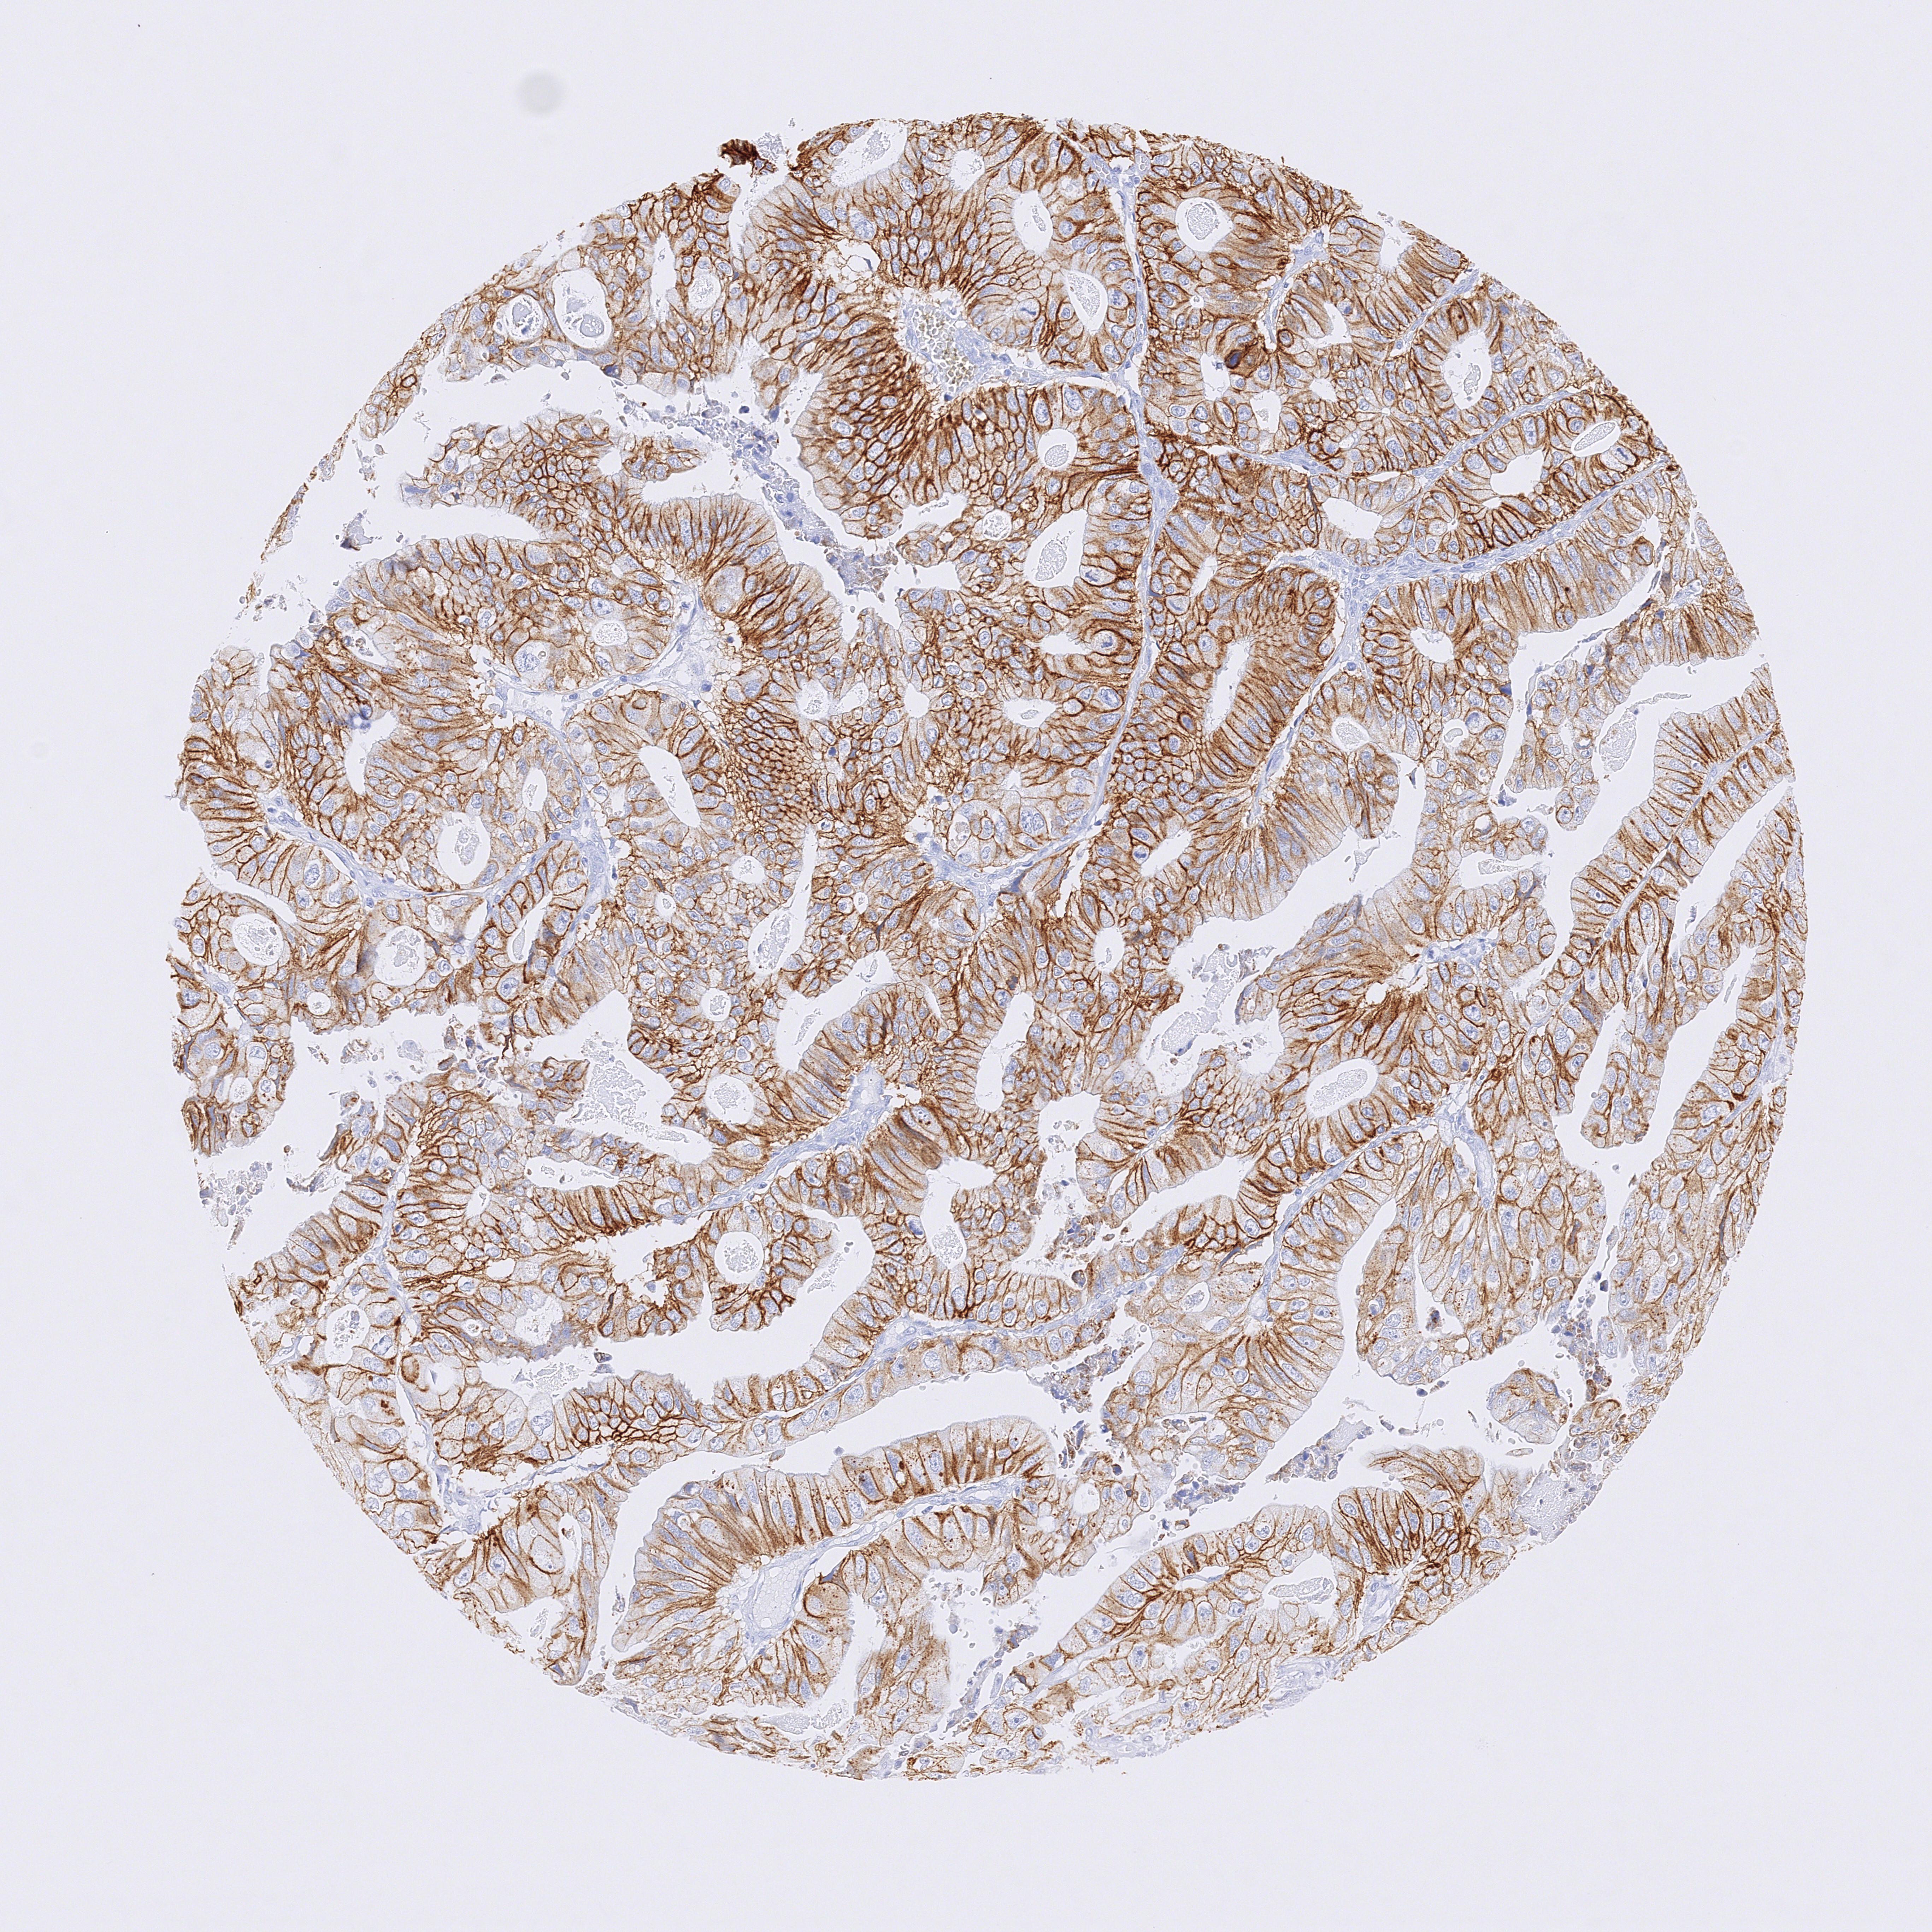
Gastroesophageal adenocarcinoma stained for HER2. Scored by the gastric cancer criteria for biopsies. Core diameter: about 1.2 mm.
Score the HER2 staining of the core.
Score 3+, which is positive.